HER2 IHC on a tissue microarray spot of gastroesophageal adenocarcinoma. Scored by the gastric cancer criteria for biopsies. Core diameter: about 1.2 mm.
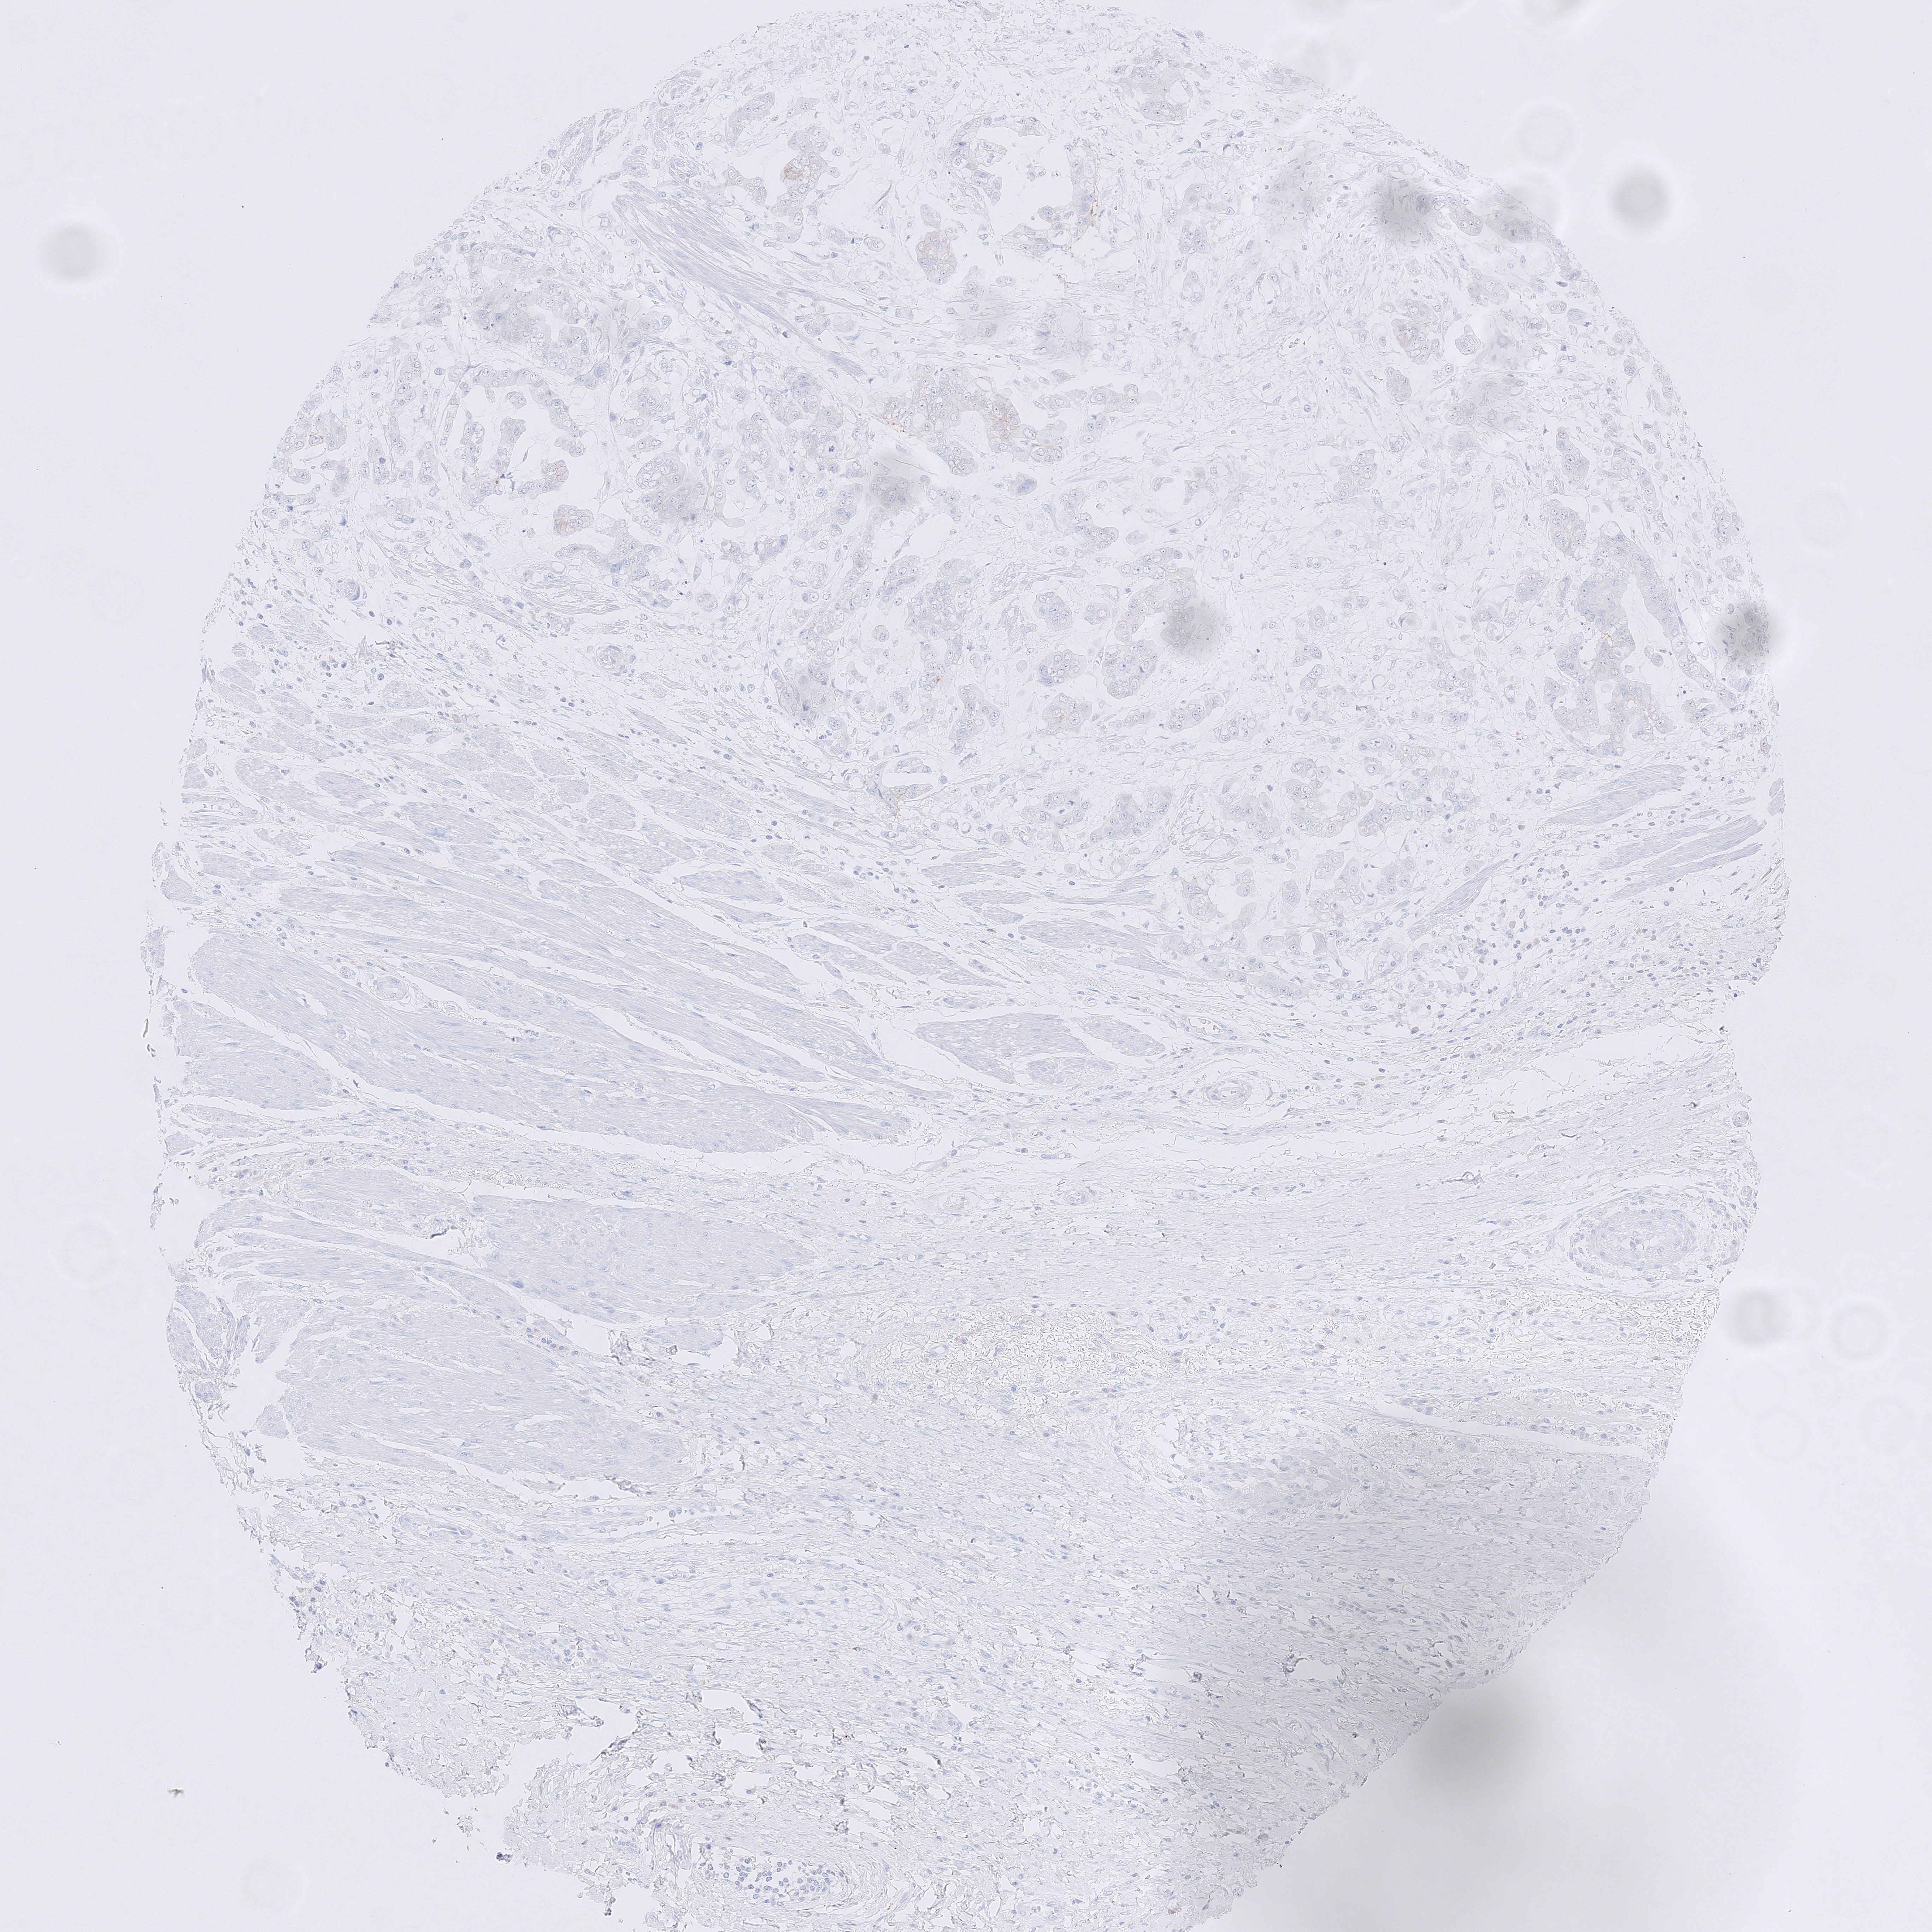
The core is HER2-negative.